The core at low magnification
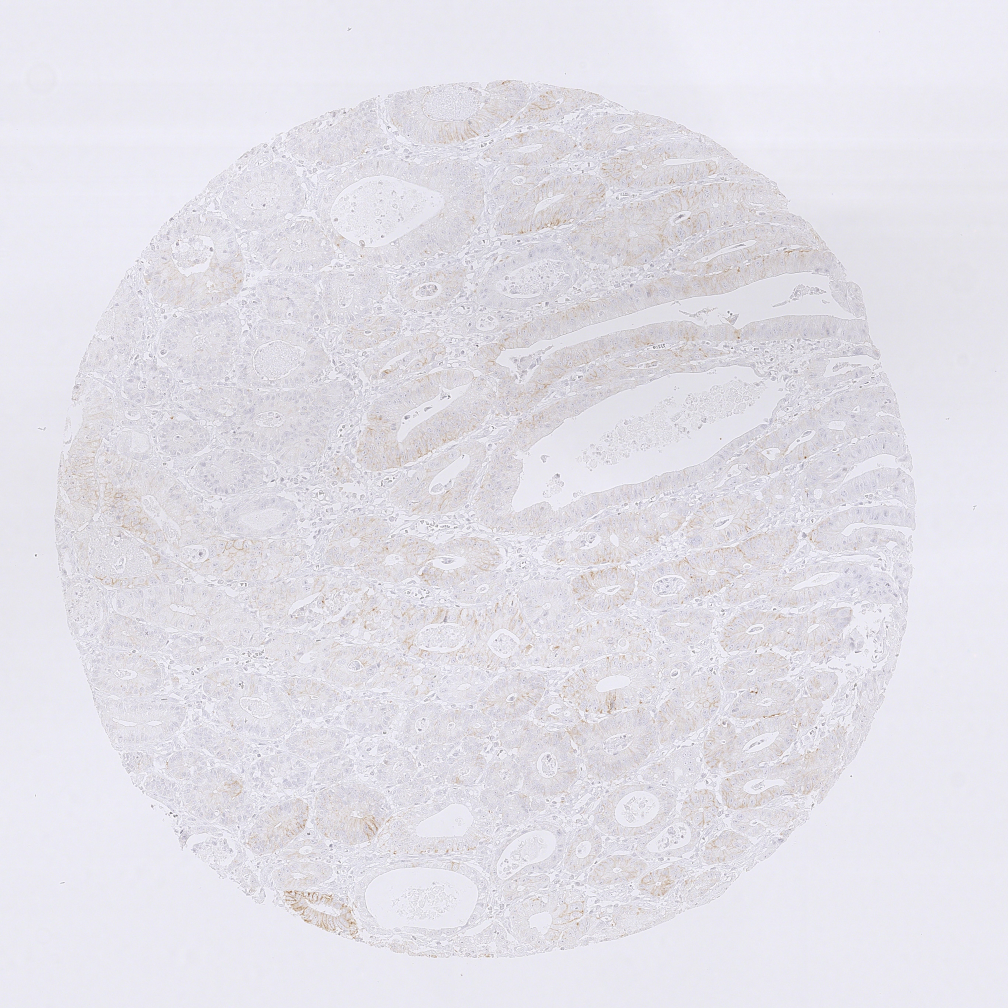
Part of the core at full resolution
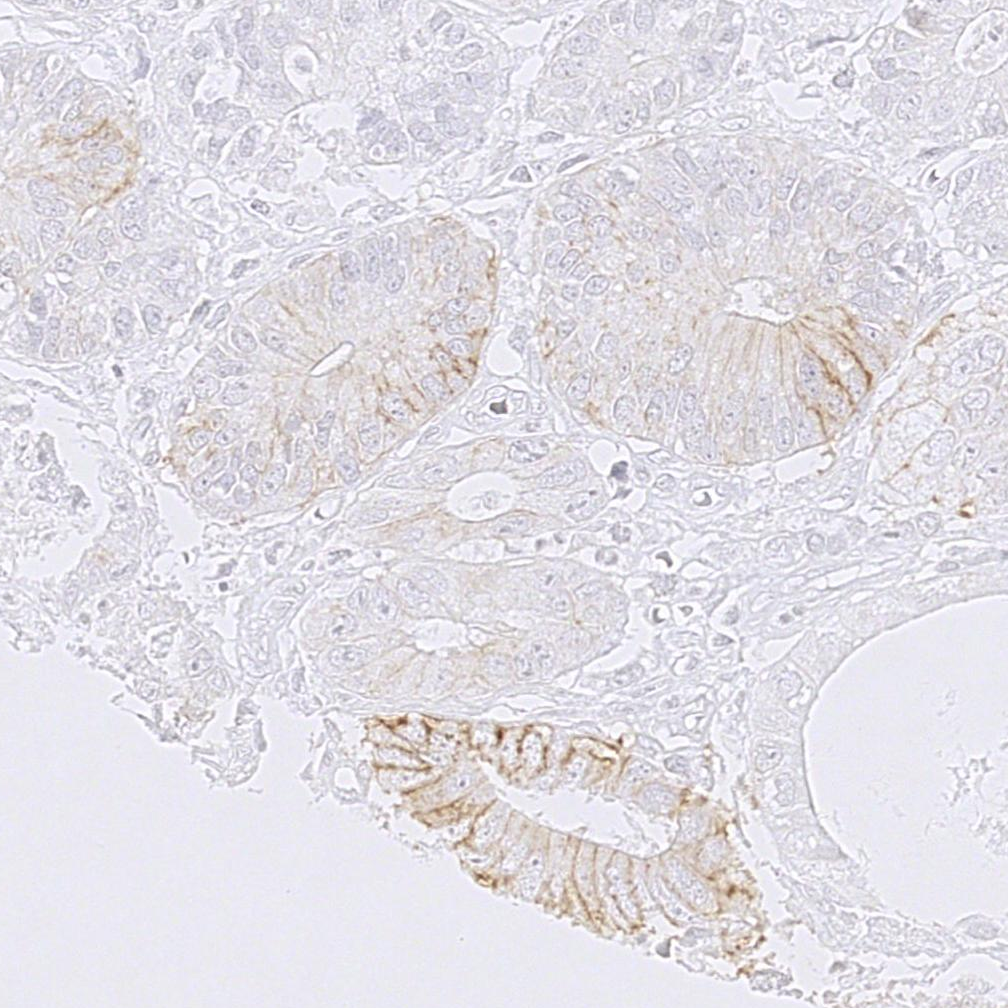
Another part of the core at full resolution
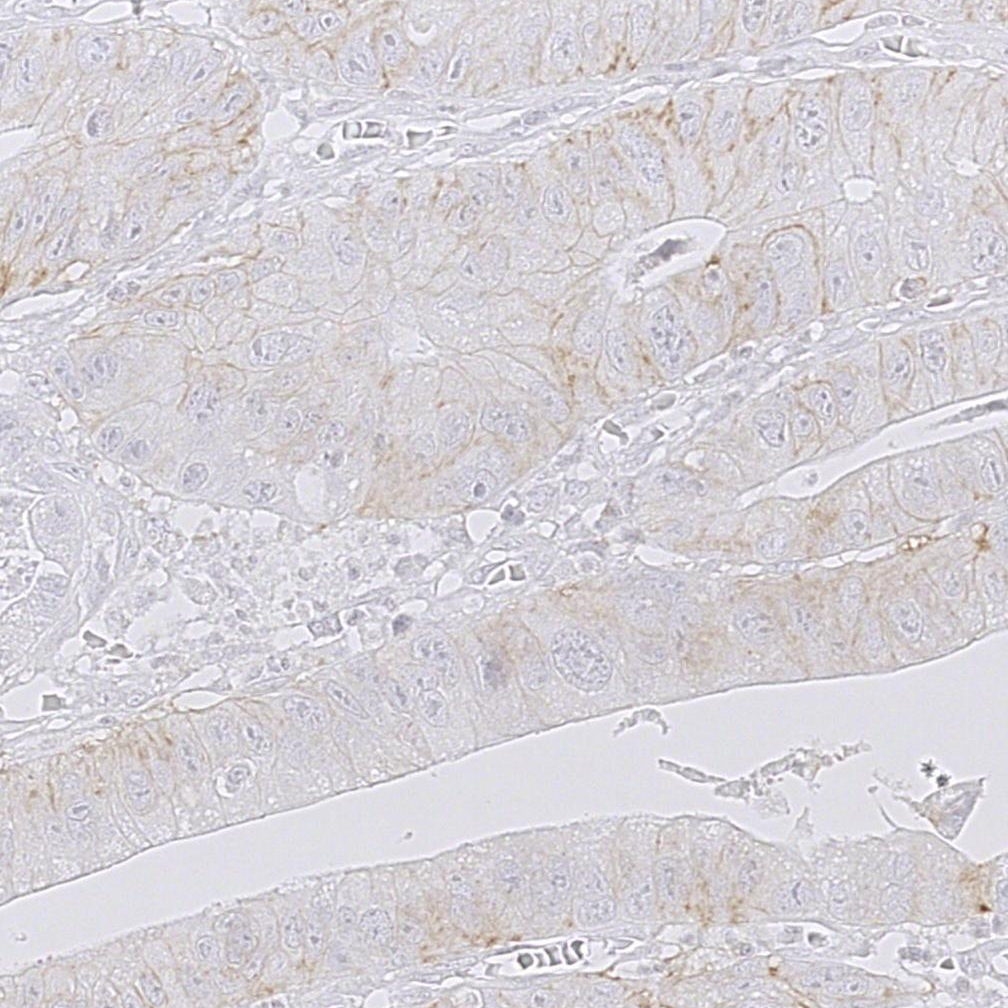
HER2 immunohistochemistry of a gastroesophageal adenocarcinoma, tissue microarray core.
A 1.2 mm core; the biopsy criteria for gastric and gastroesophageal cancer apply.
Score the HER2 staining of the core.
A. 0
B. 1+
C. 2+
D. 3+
C. 2+
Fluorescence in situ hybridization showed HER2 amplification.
The final HER2 status is positive.